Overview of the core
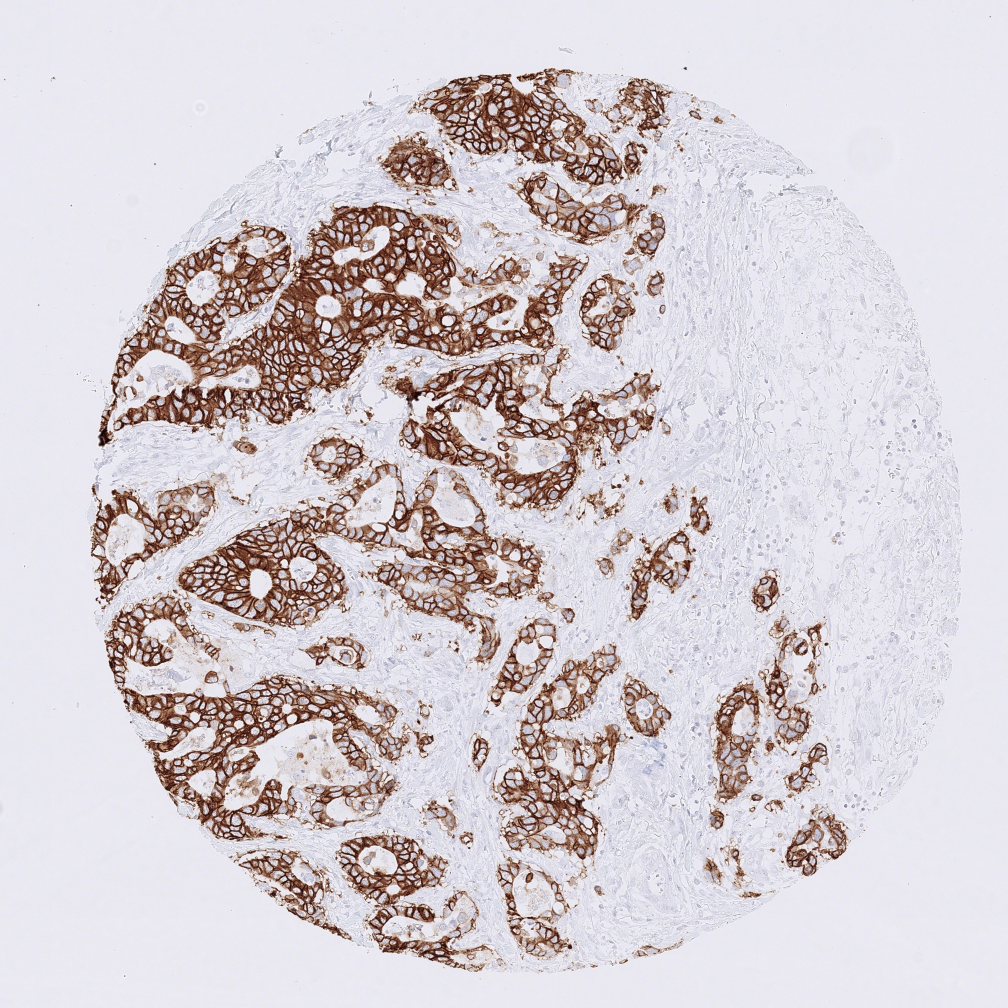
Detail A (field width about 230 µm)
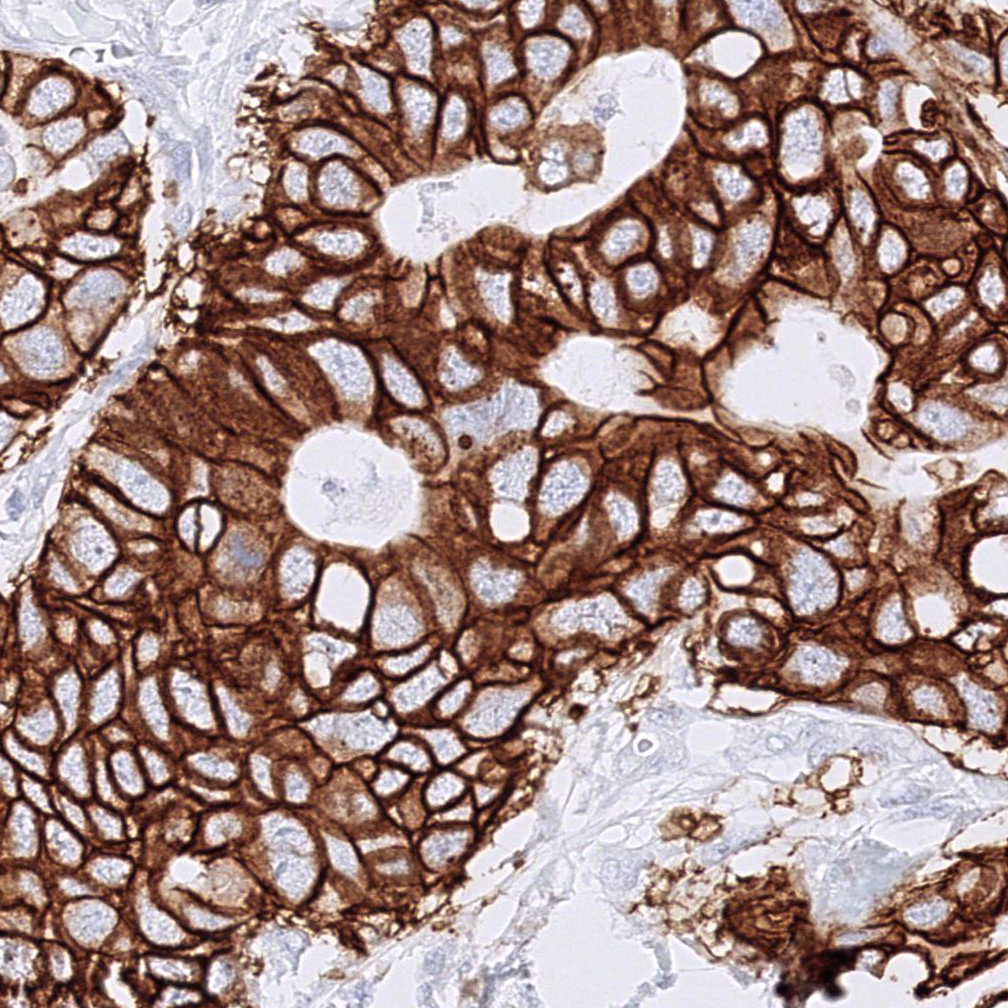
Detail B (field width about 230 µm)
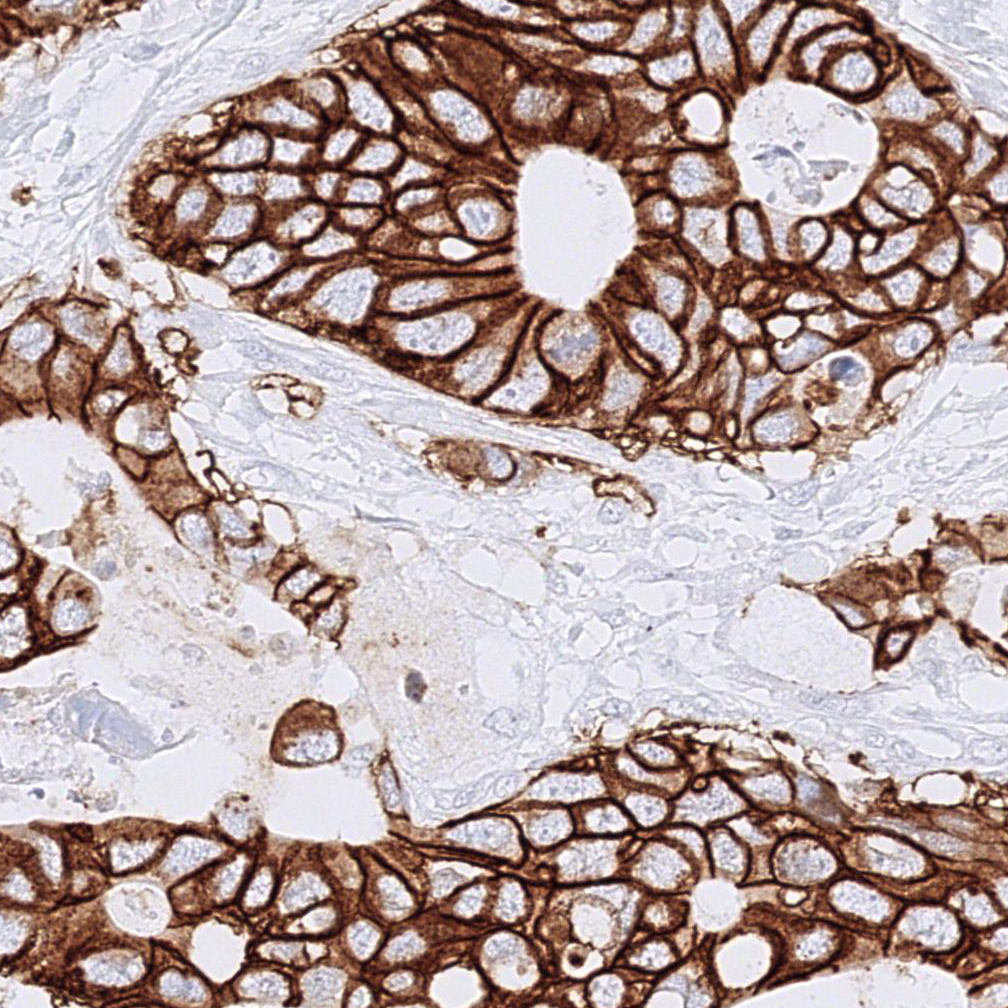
Gastroesophageal adenocarcinoma stained for HER2.
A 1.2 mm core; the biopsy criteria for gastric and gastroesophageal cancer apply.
HER2 IHC score 3+, defined as strong complete, basolateral or lateral membrane staining in a group of at least 5 tumor cells. The result is positive.